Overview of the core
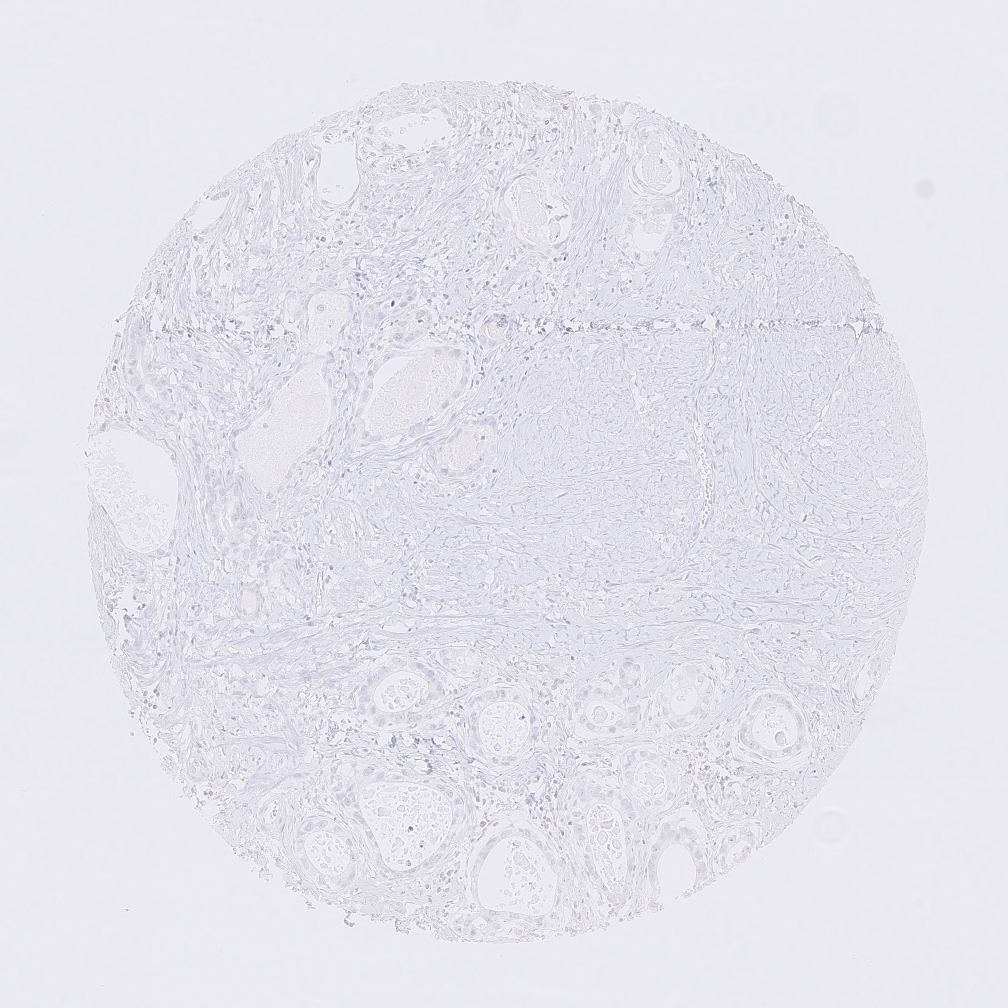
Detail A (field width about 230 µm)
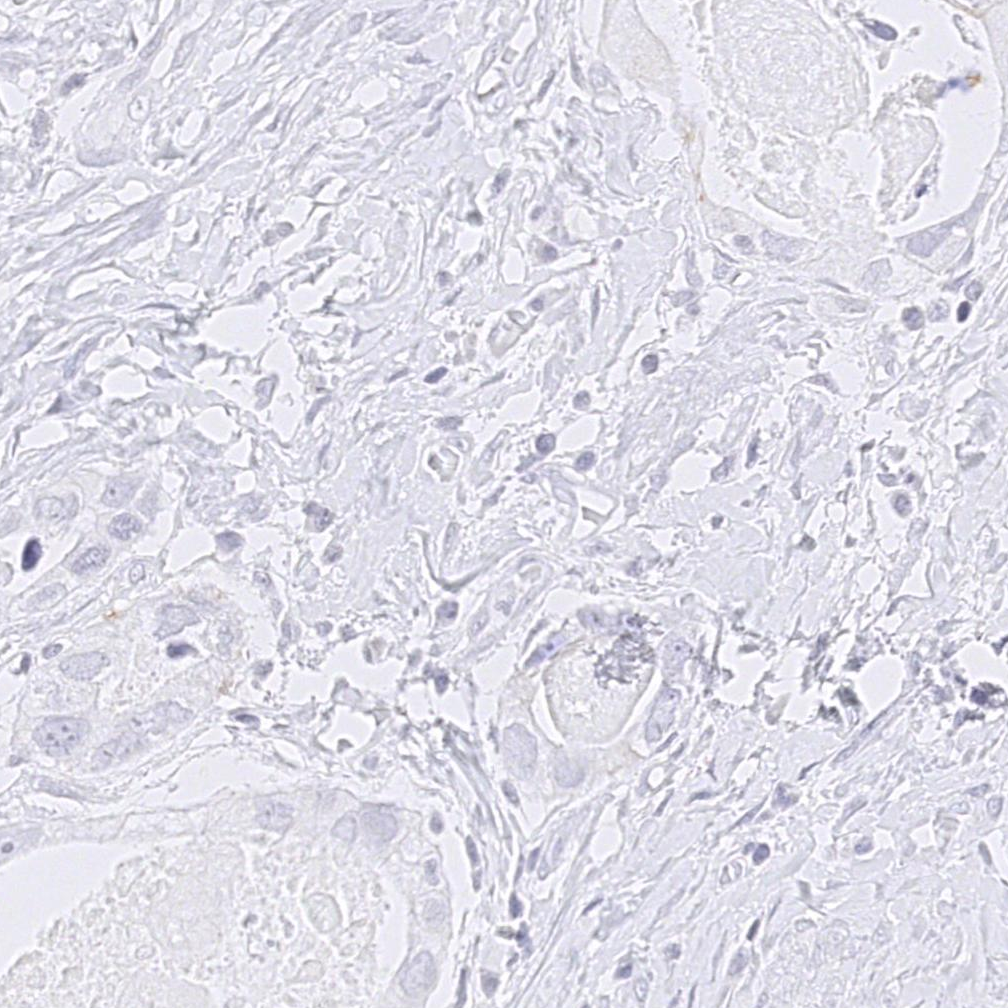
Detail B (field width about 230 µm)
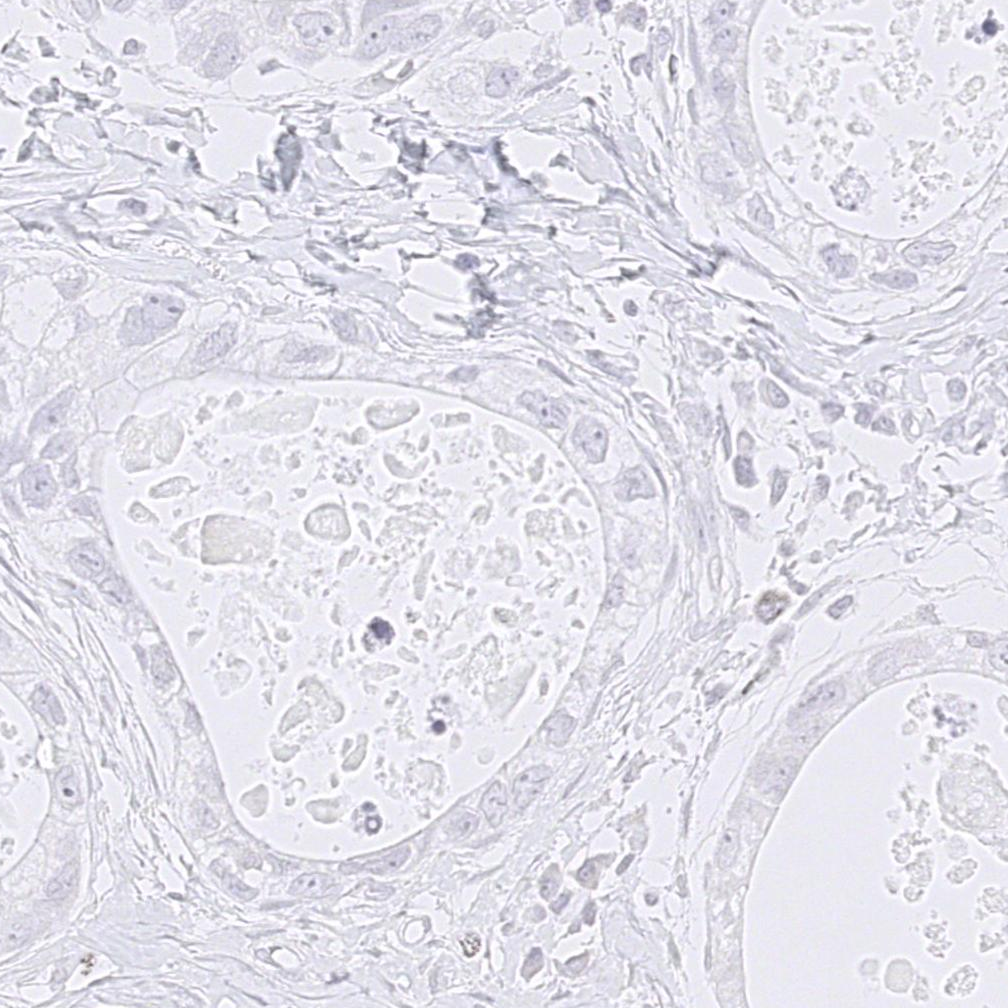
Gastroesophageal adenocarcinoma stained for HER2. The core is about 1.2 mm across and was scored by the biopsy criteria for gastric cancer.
HER2 score: 0
Interpretation: negative